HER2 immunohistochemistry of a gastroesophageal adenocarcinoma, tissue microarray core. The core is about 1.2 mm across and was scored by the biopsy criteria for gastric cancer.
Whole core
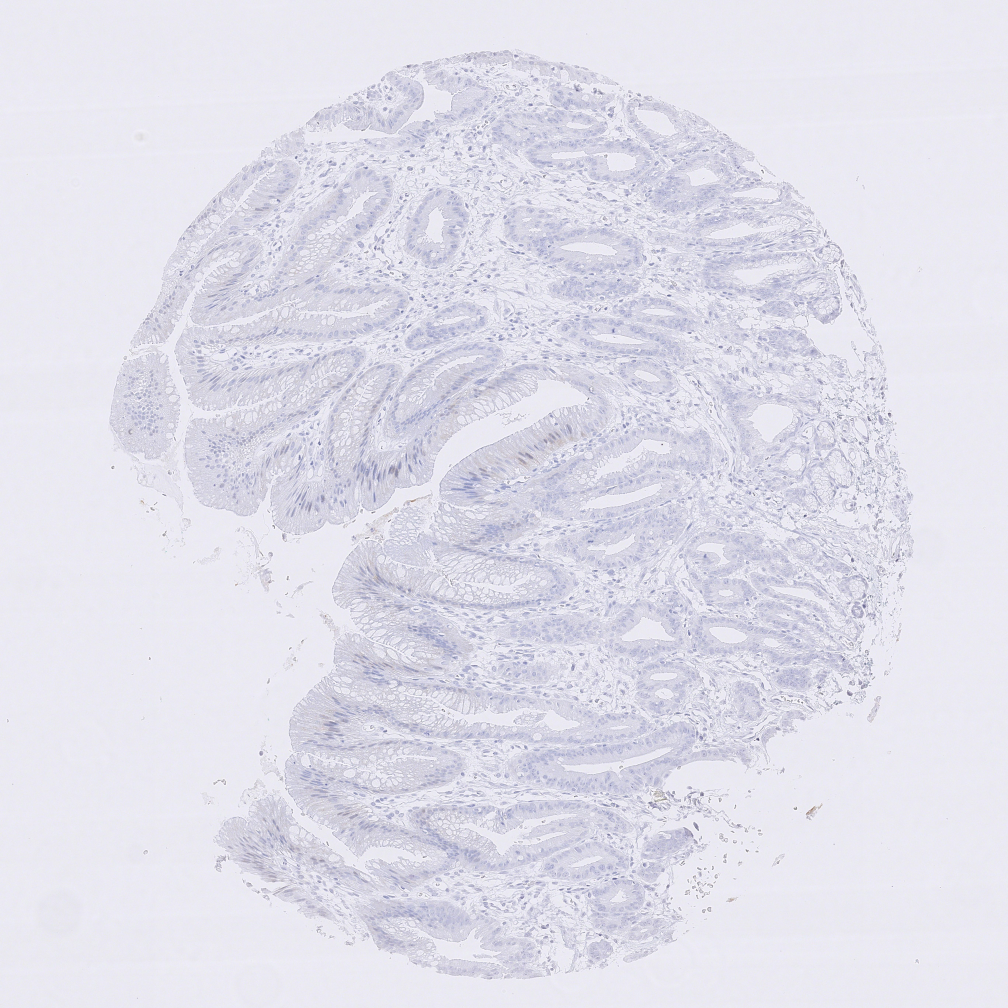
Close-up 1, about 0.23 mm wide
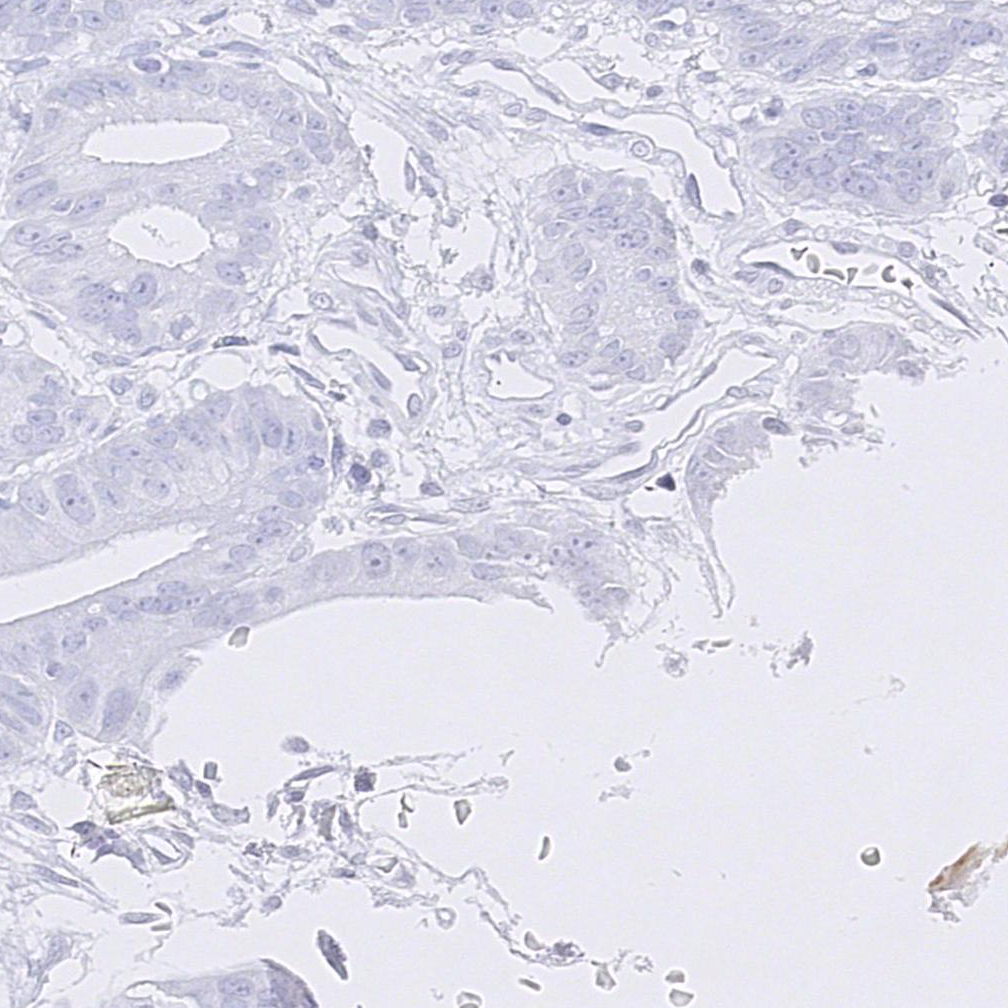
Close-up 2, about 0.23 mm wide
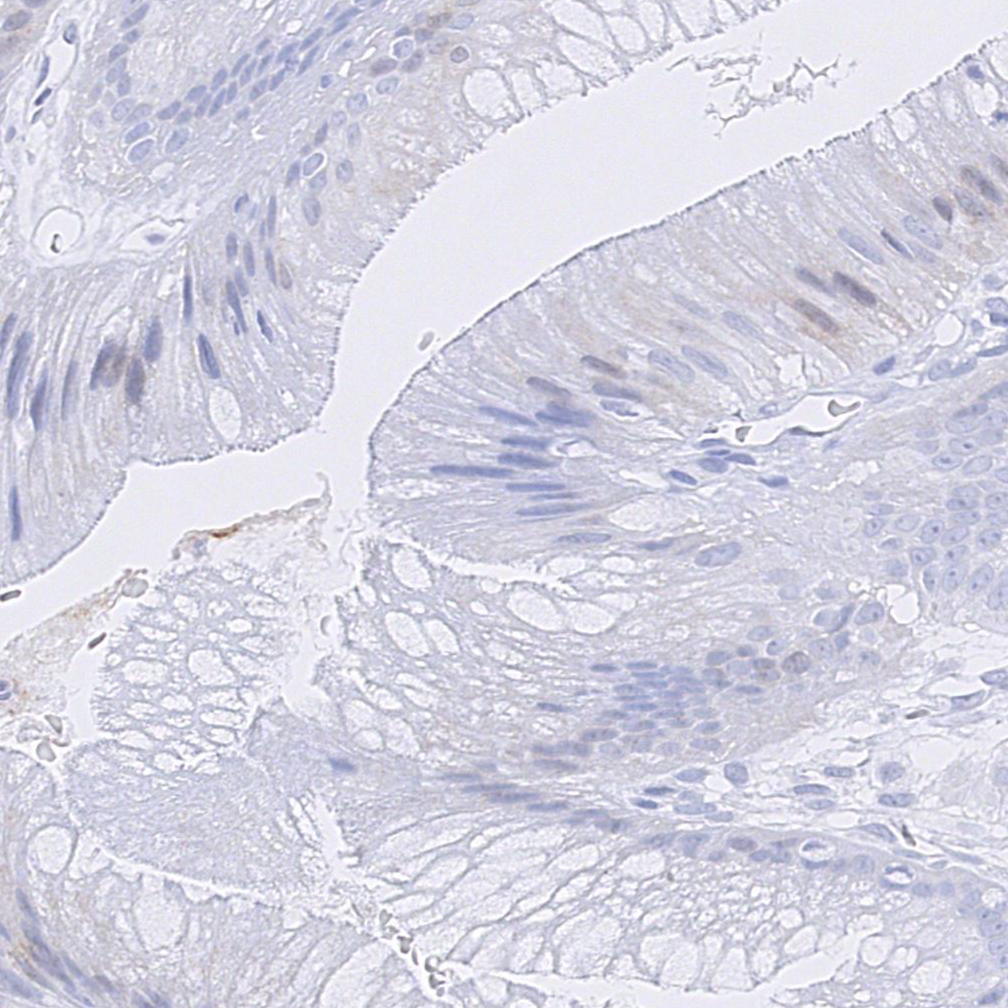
Score 0, which is negative.